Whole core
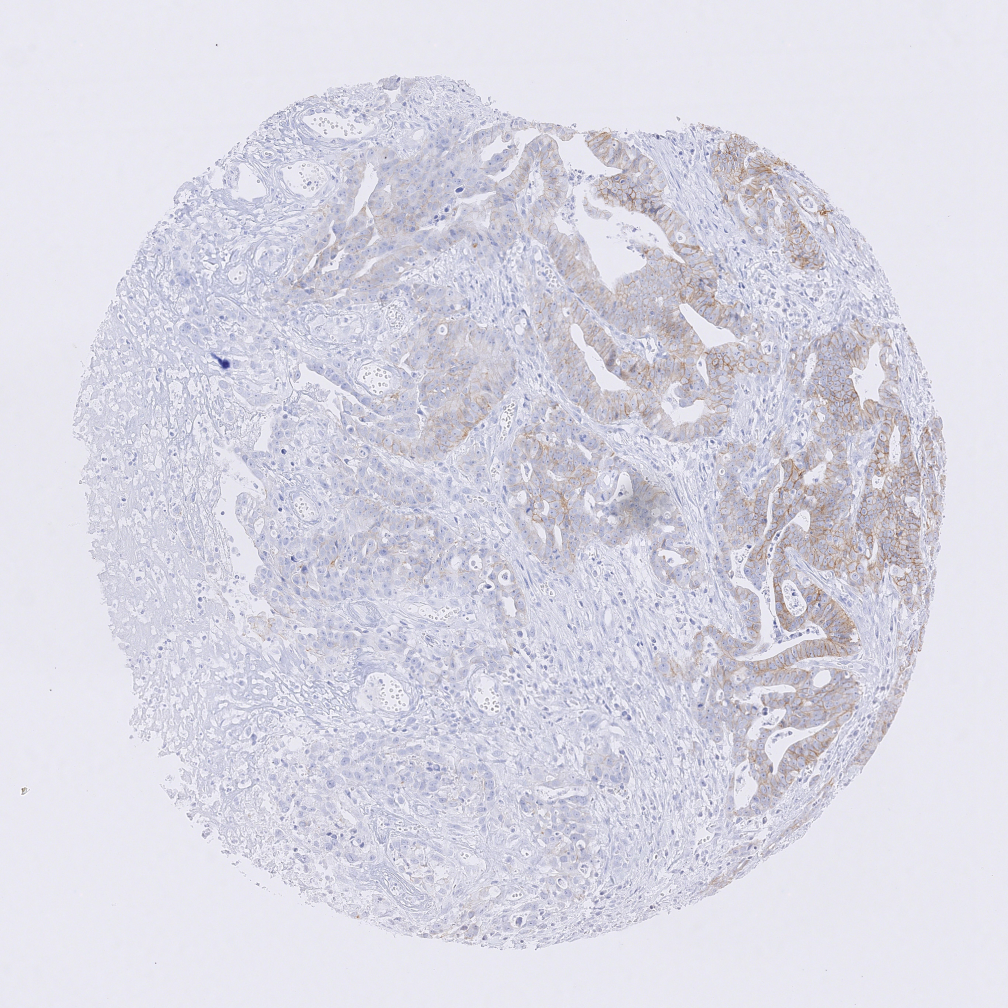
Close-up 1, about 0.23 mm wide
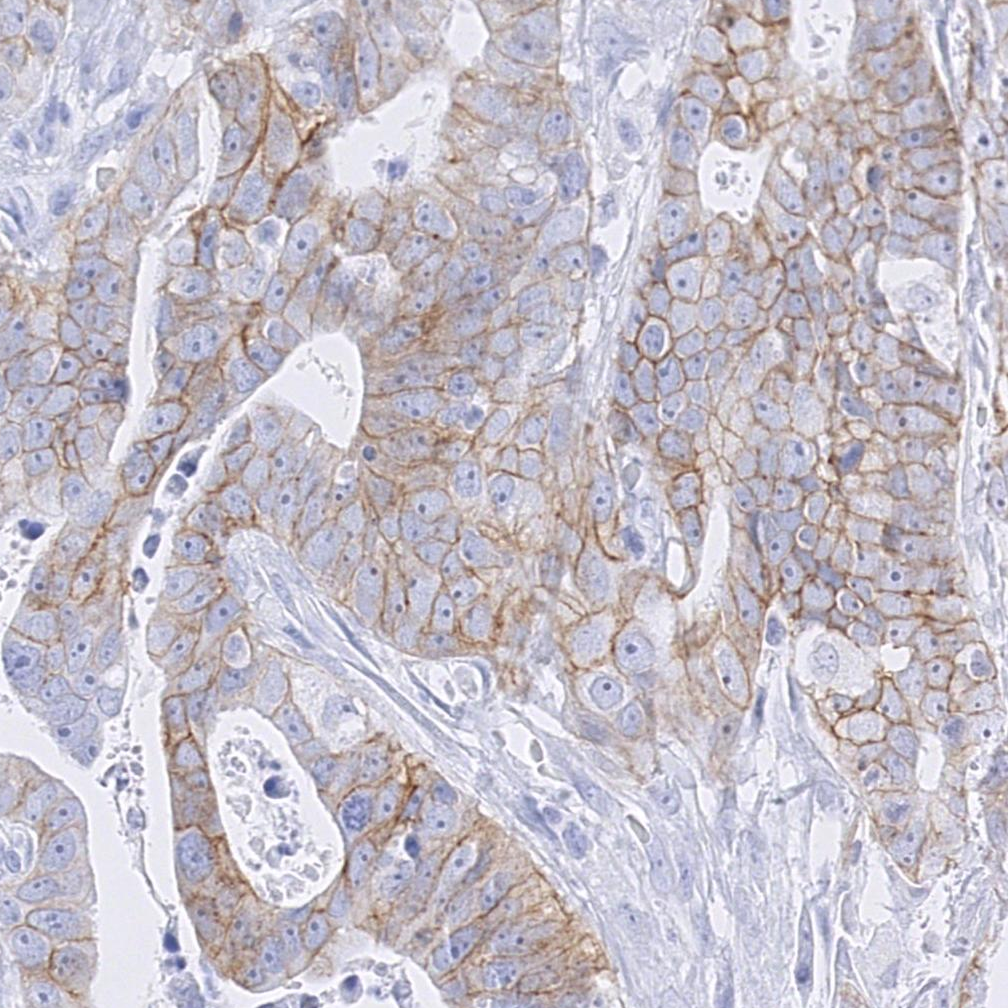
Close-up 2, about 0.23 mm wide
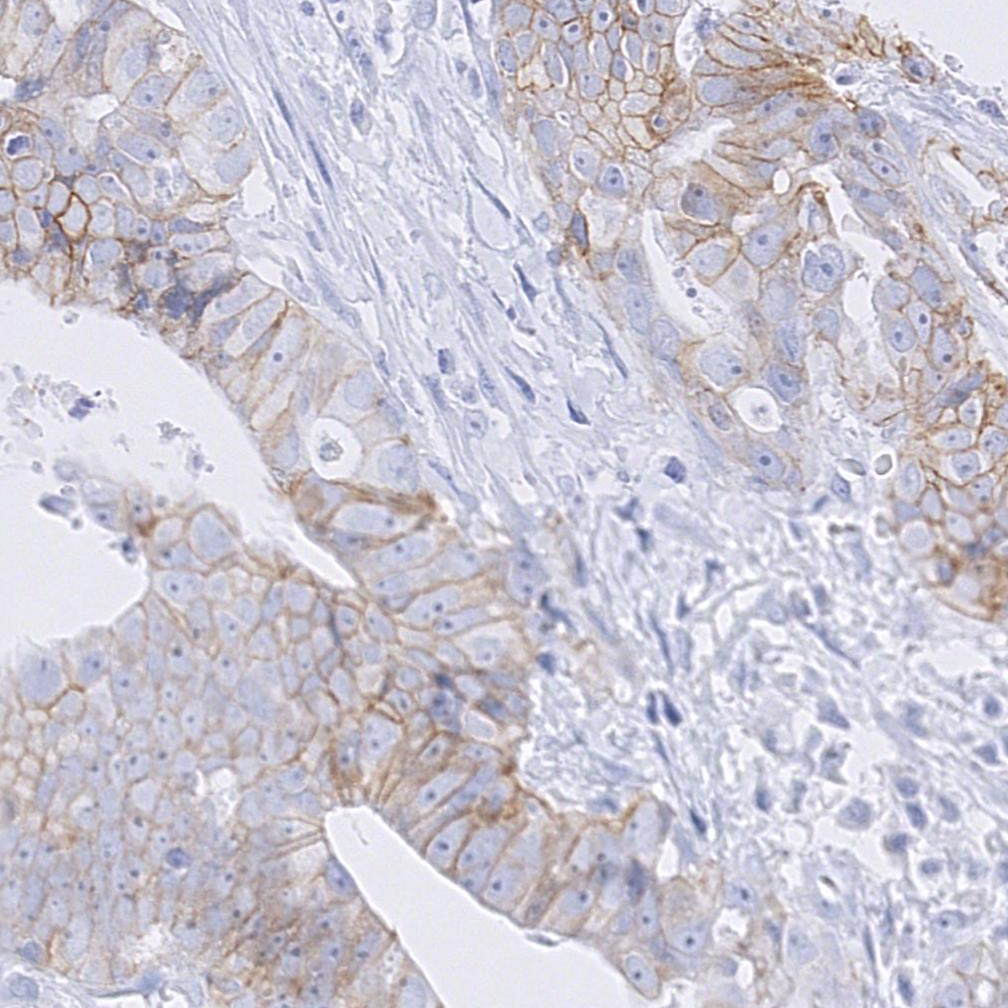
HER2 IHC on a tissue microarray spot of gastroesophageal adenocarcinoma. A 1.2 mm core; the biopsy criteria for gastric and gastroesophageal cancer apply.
IHC score: 2+
Interpretation: equivocal
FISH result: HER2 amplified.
Final HER2 status: positive.